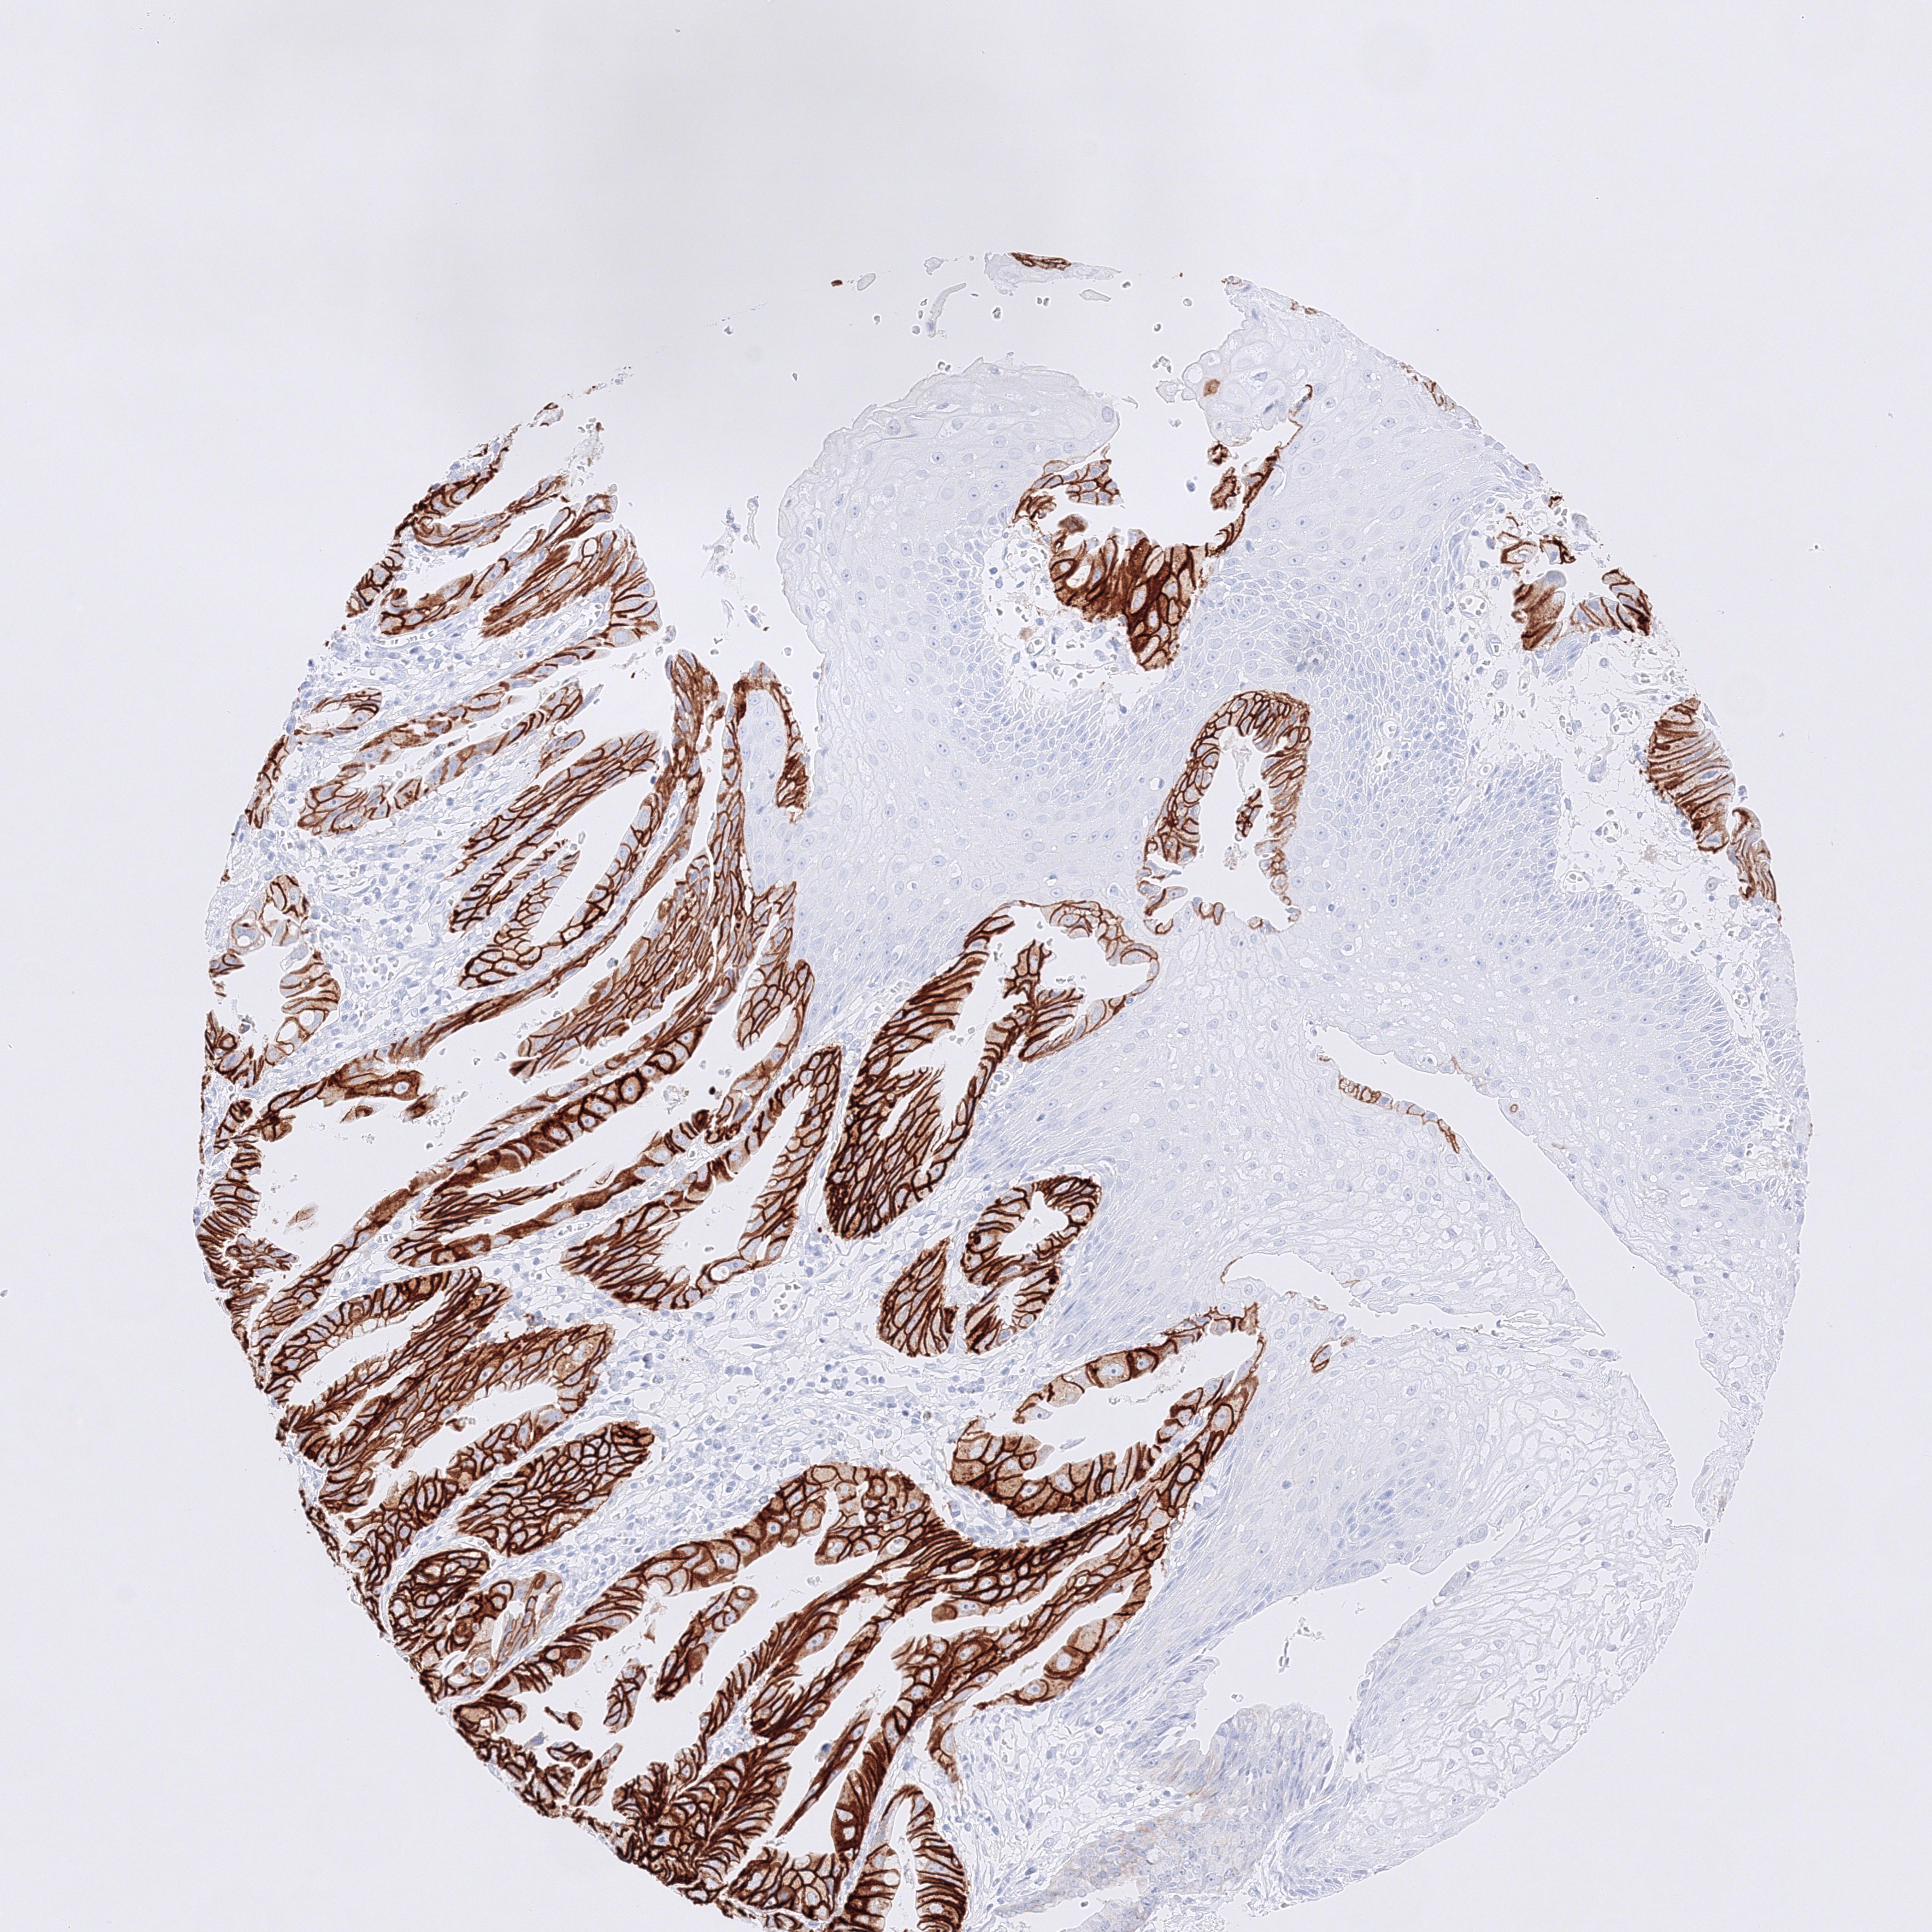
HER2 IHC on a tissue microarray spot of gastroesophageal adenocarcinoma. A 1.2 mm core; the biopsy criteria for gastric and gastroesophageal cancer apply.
Score 3+, which is positive.